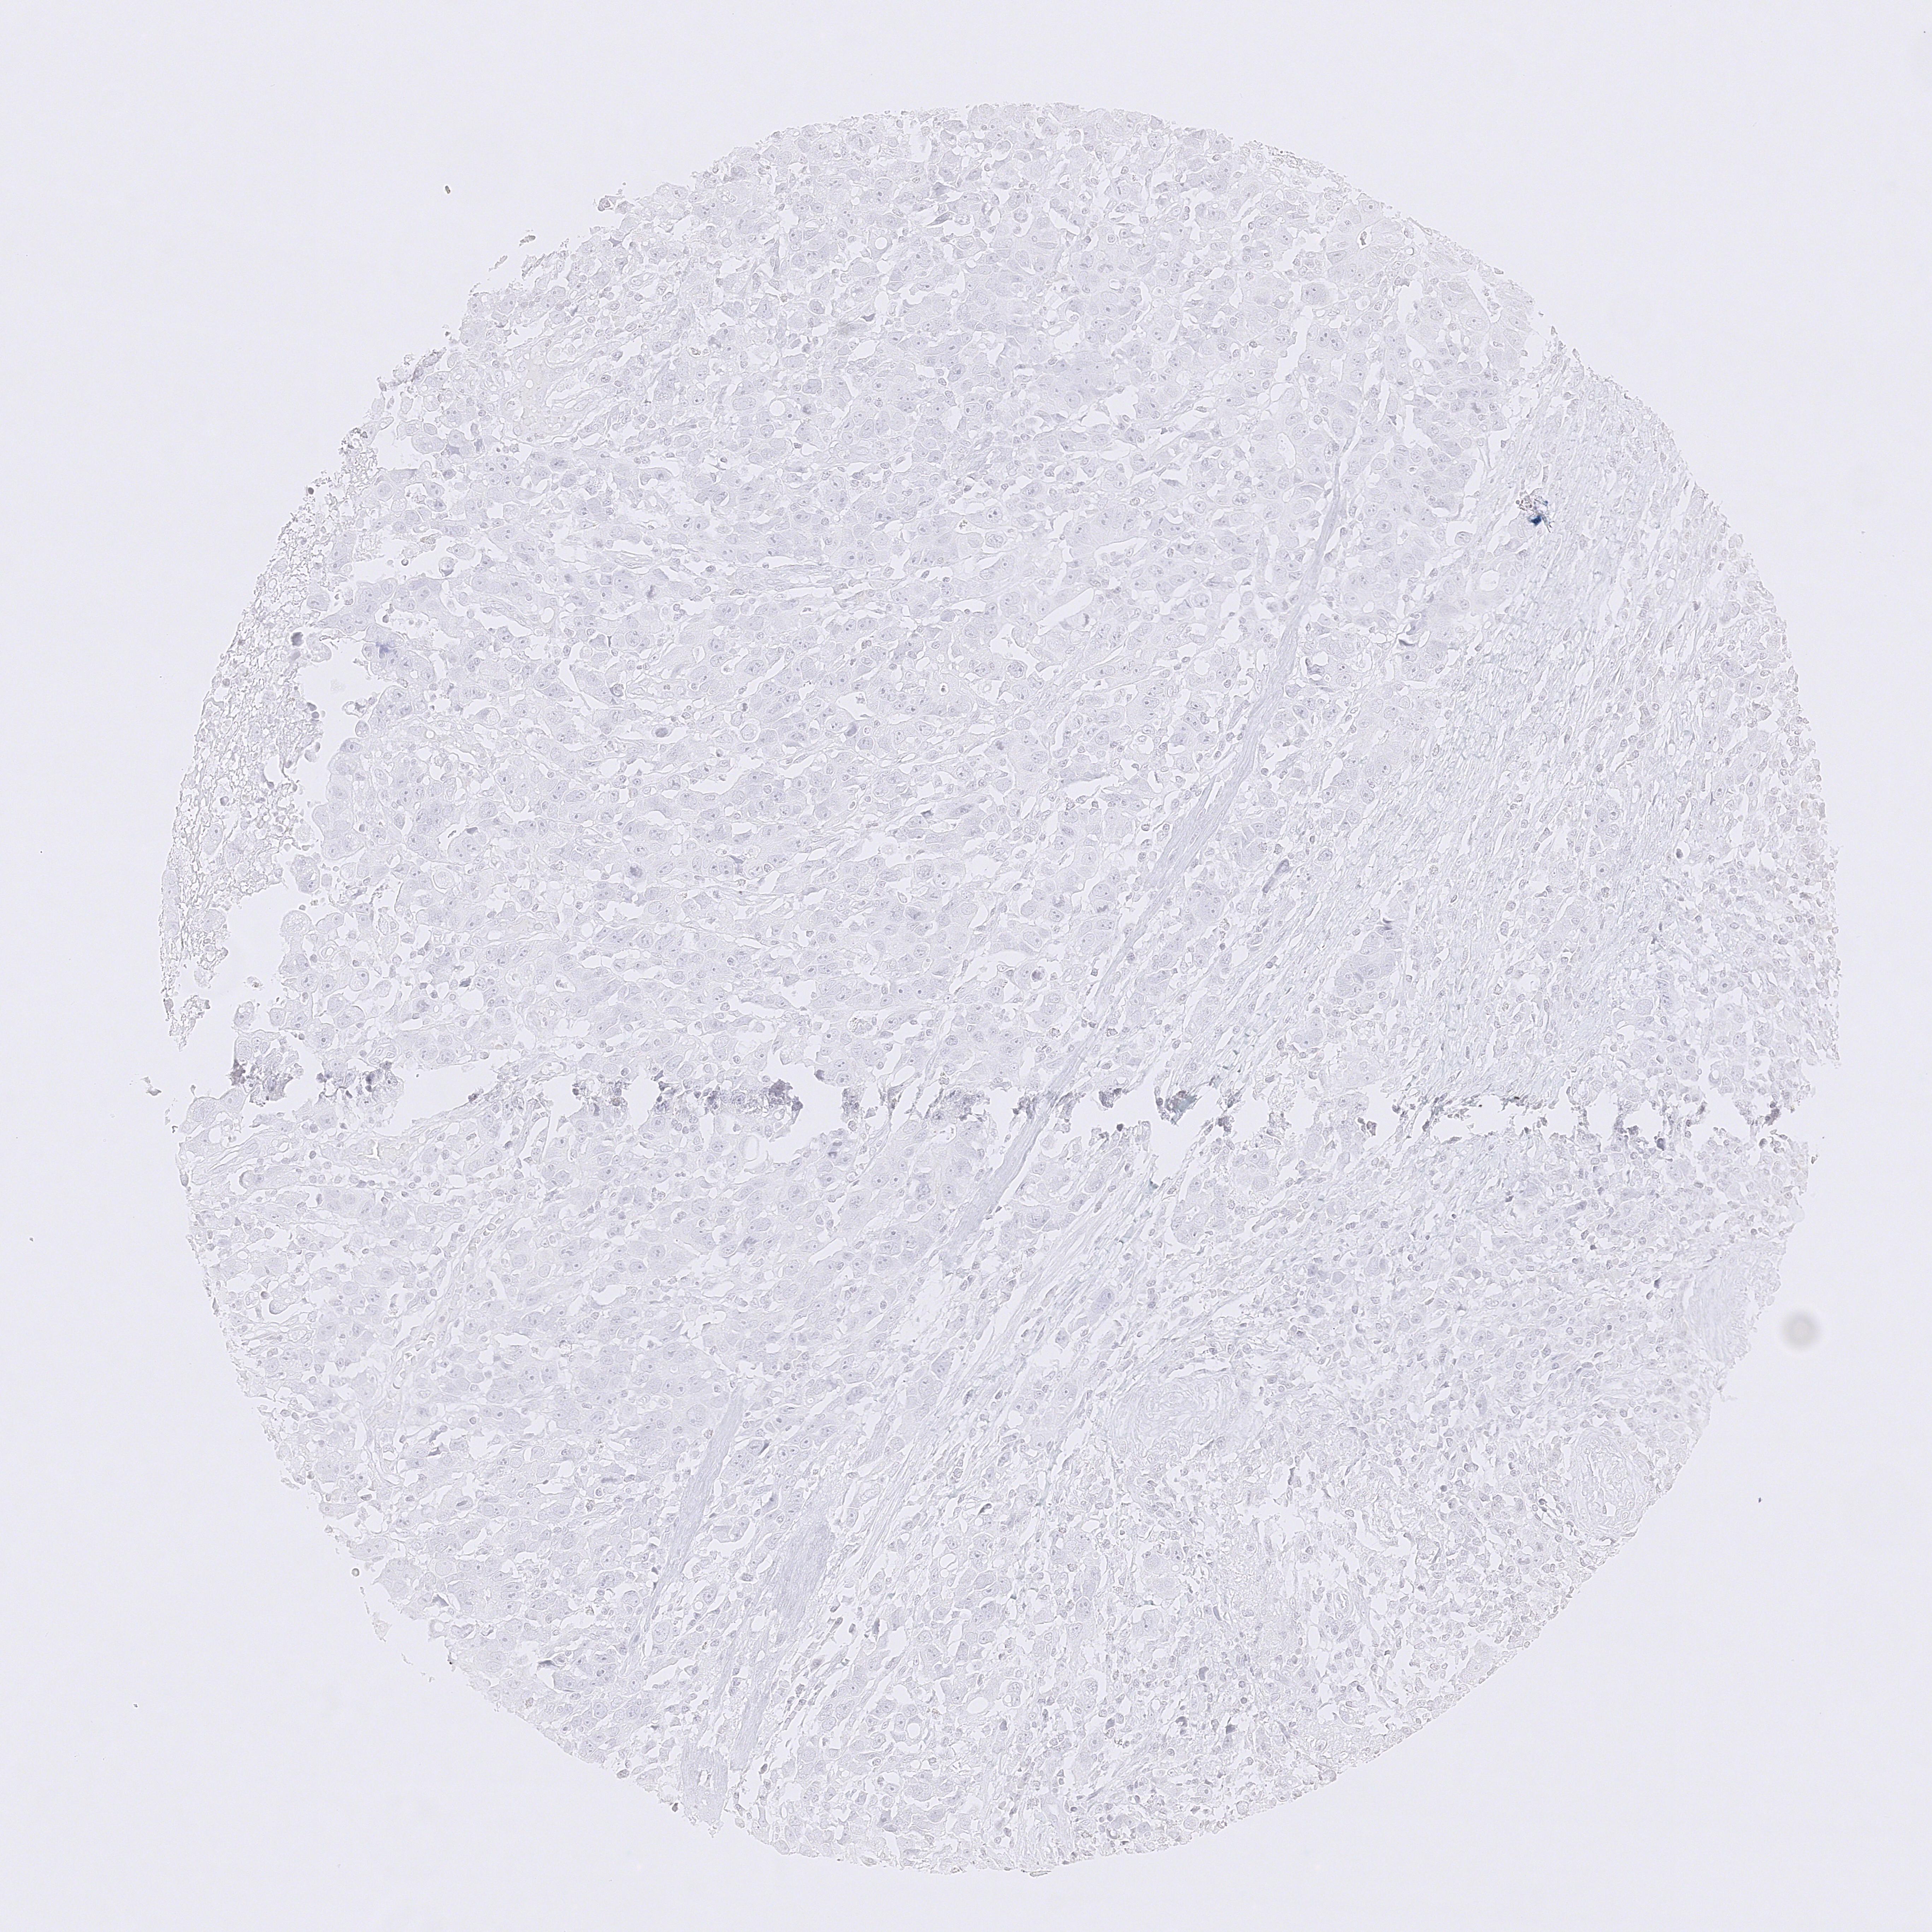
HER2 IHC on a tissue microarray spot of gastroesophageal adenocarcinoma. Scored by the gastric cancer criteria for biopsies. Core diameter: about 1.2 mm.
{"her2_ihc_score": "0", "interpretation": "negative"}